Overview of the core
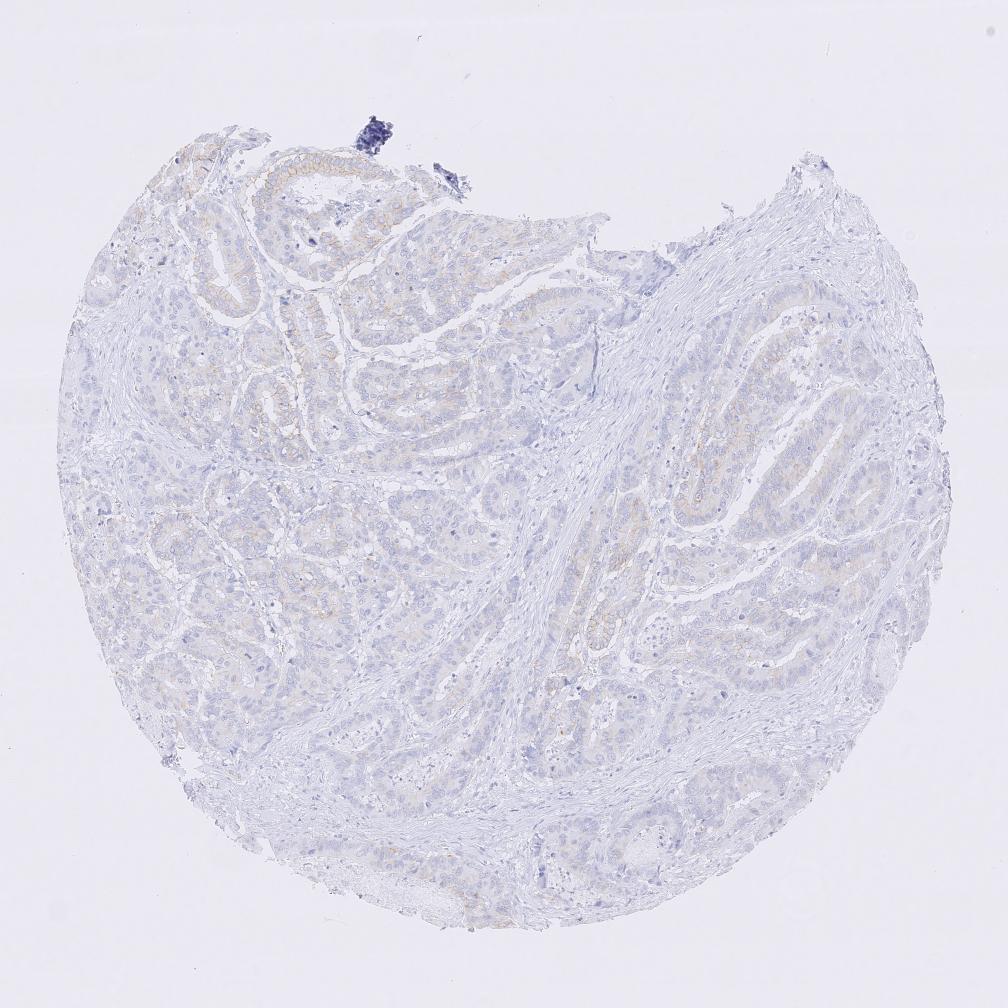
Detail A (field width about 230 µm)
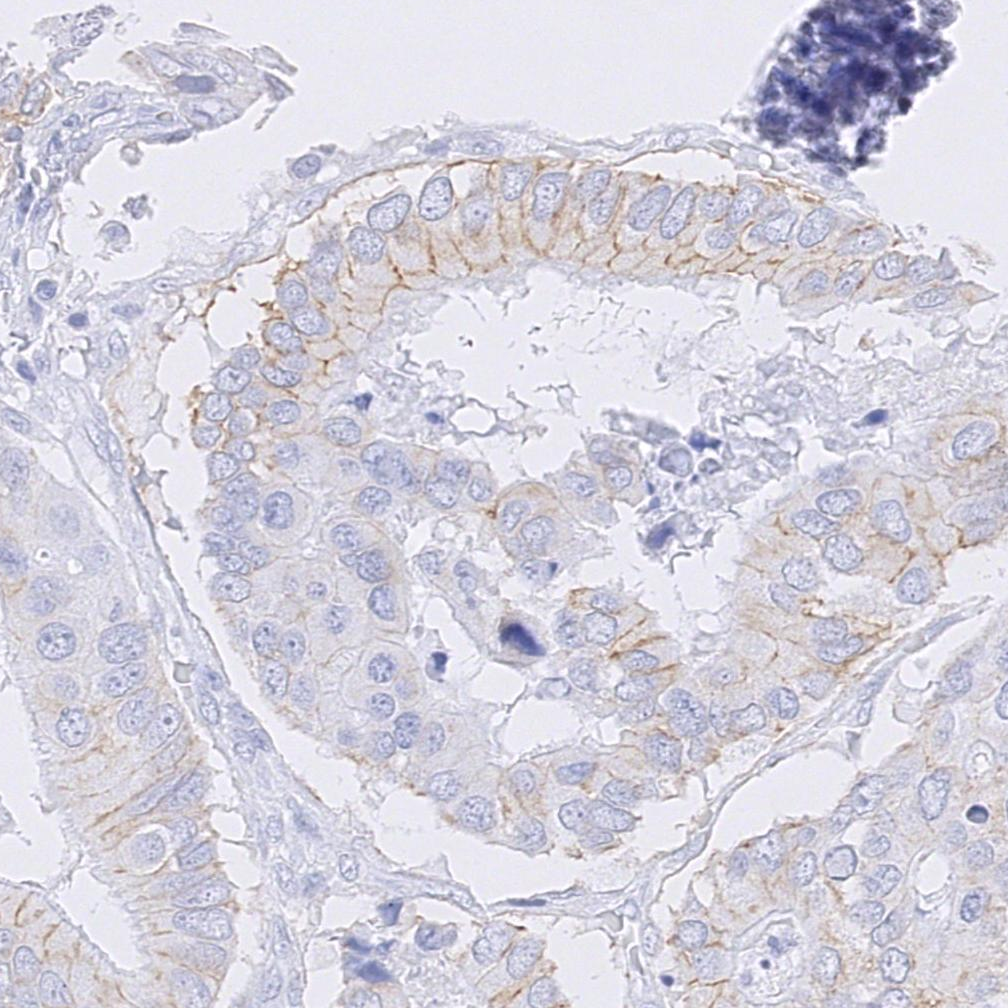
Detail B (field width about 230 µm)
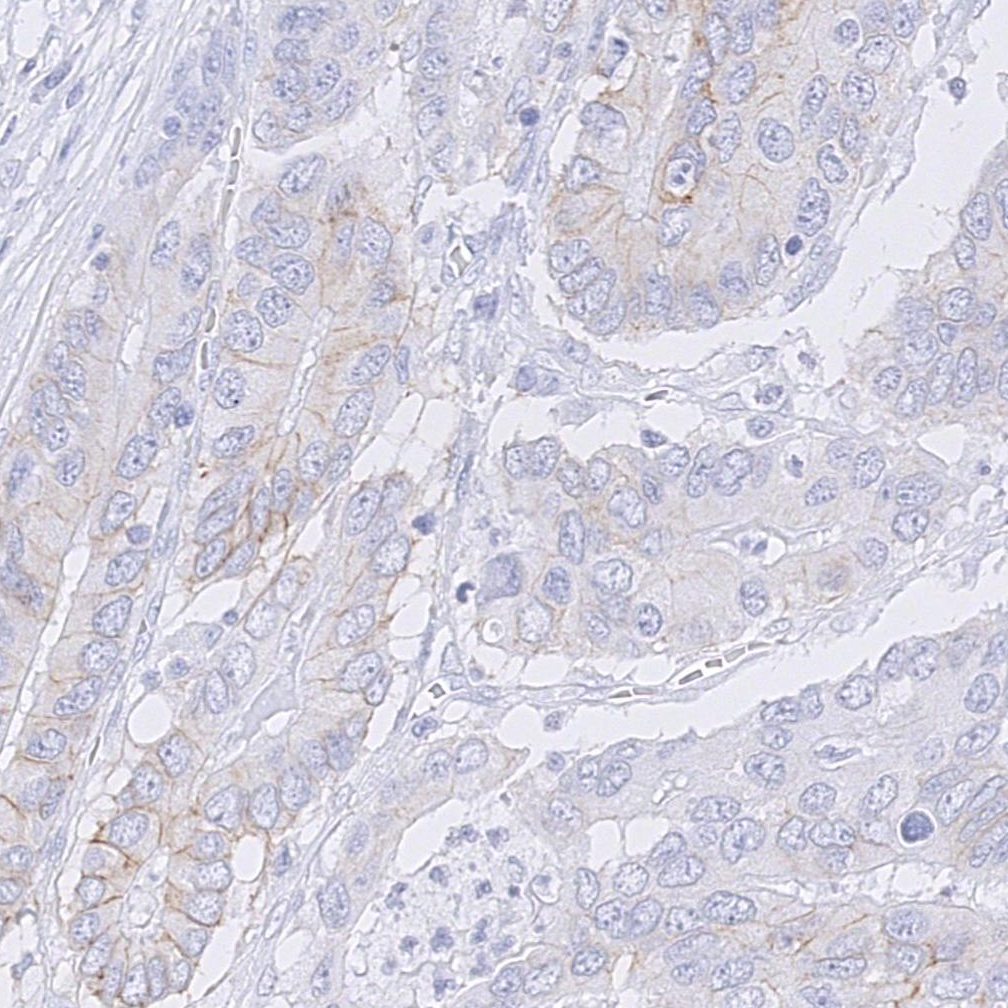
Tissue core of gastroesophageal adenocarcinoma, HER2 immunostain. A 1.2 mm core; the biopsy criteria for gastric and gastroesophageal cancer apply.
IHC score 0, negative.